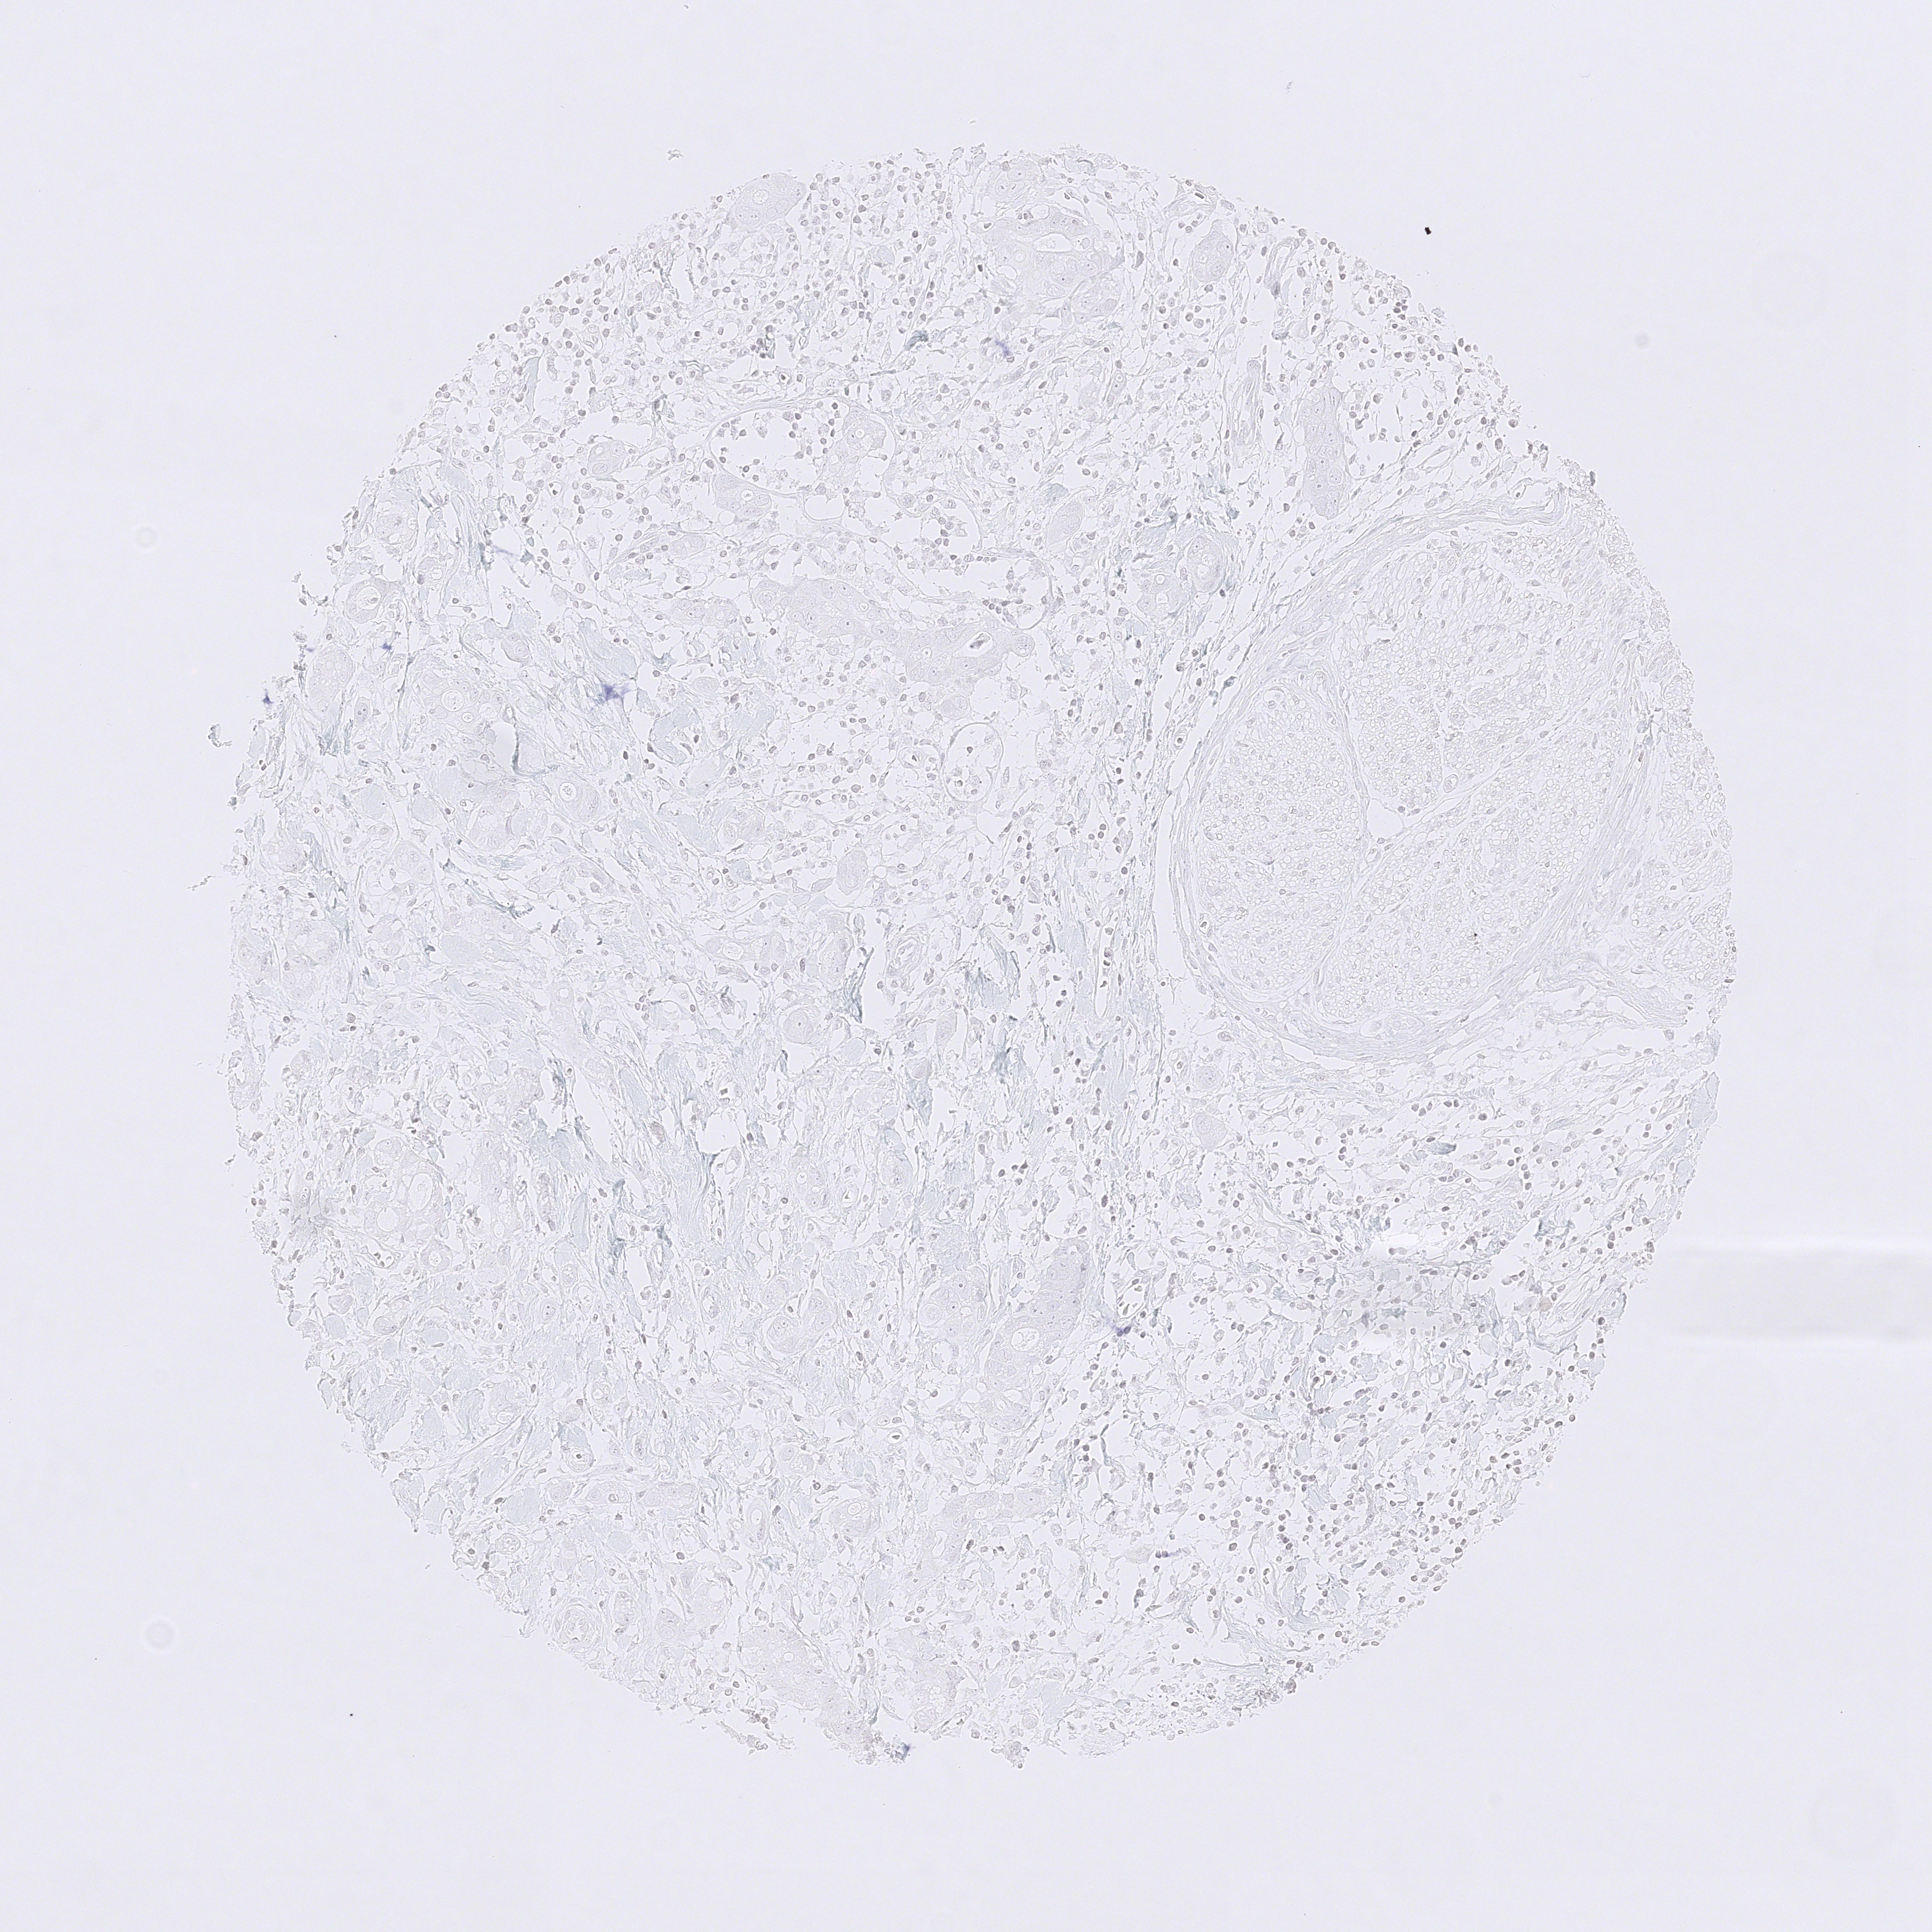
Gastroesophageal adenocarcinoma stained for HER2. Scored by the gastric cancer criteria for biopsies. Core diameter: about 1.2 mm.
HER2 score: 0, negative. This score means no membrane staining, or staining in fewer than 5 tumor cells.